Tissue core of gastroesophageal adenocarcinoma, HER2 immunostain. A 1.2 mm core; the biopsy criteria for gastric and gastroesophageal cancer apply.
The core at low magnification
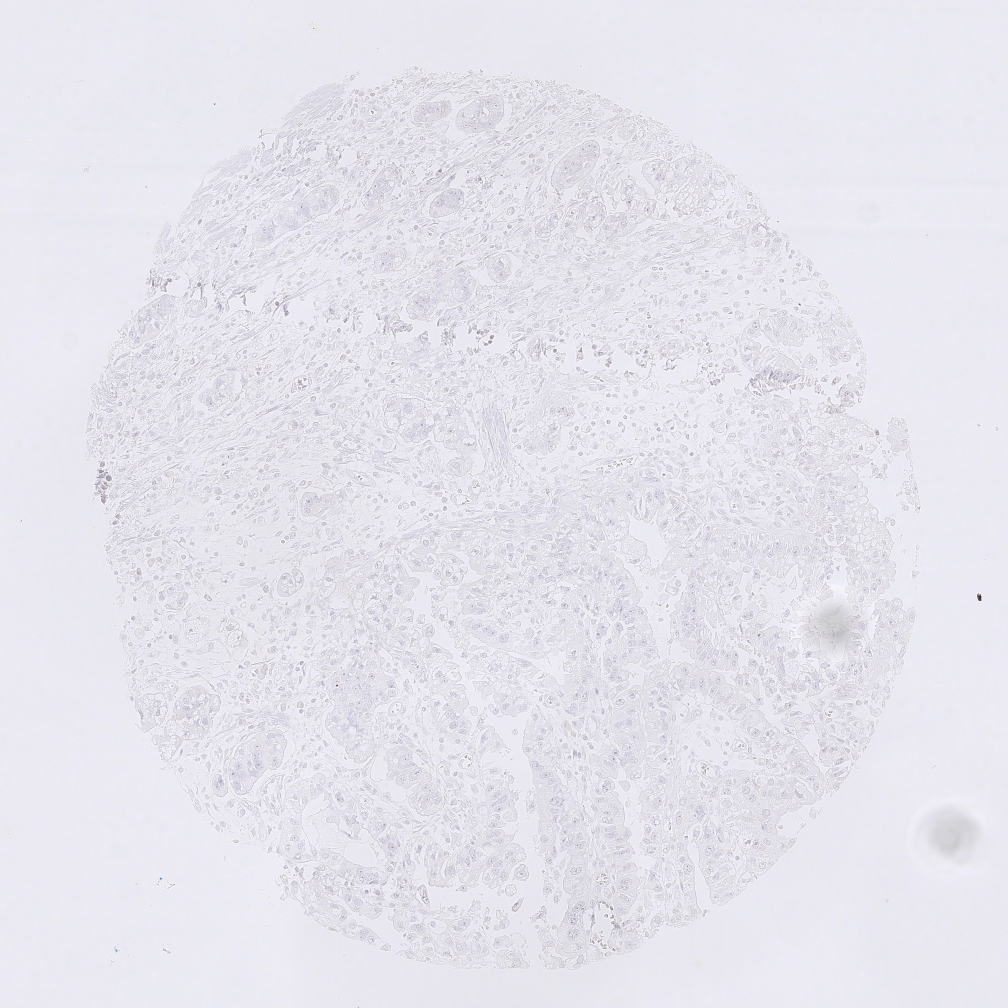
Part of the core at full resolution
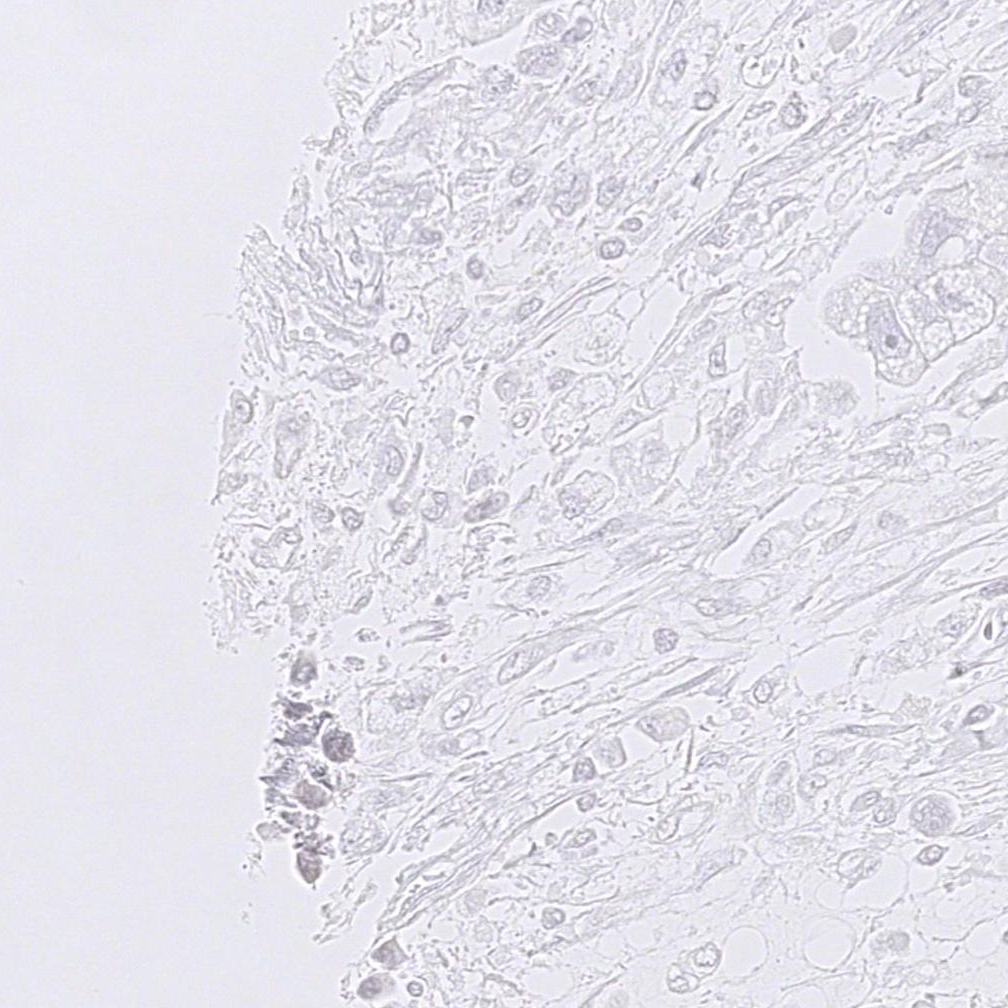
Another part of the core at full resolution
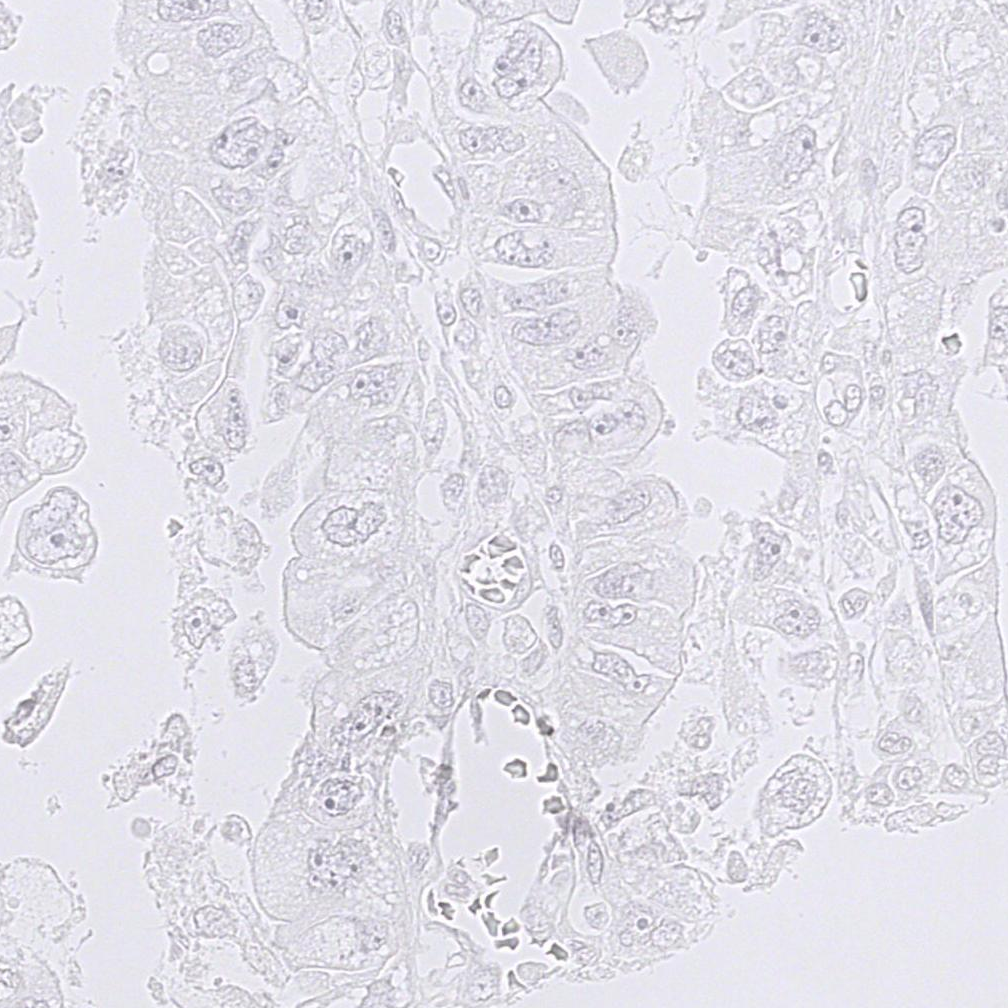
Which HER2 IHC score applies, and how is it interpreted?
HER2 IHC score: 0 (negative).